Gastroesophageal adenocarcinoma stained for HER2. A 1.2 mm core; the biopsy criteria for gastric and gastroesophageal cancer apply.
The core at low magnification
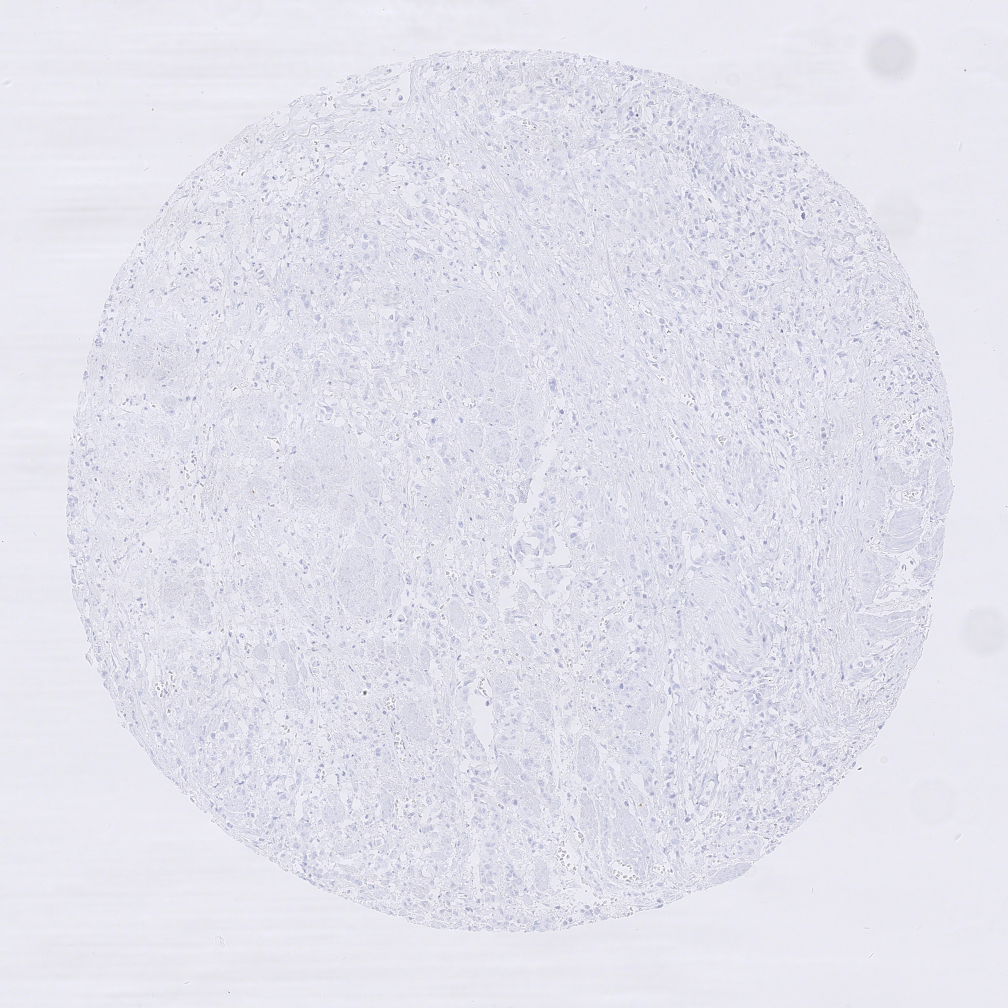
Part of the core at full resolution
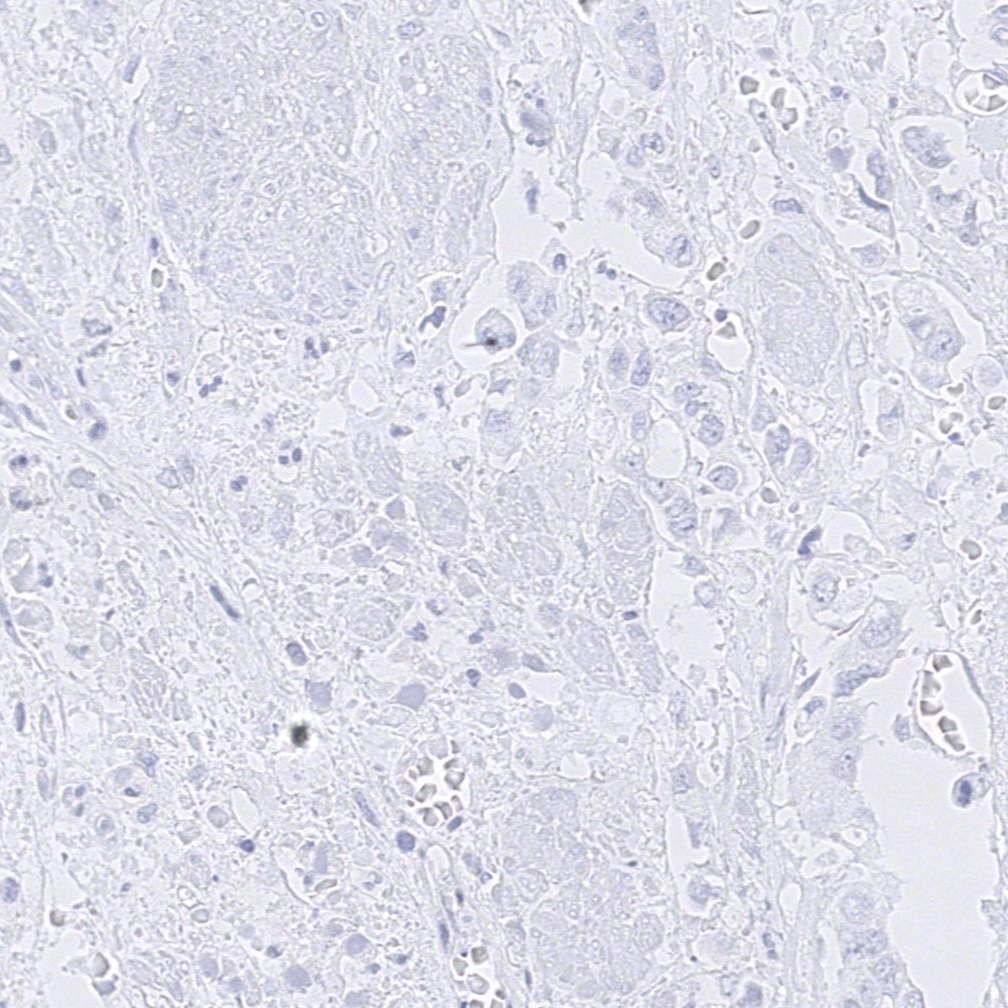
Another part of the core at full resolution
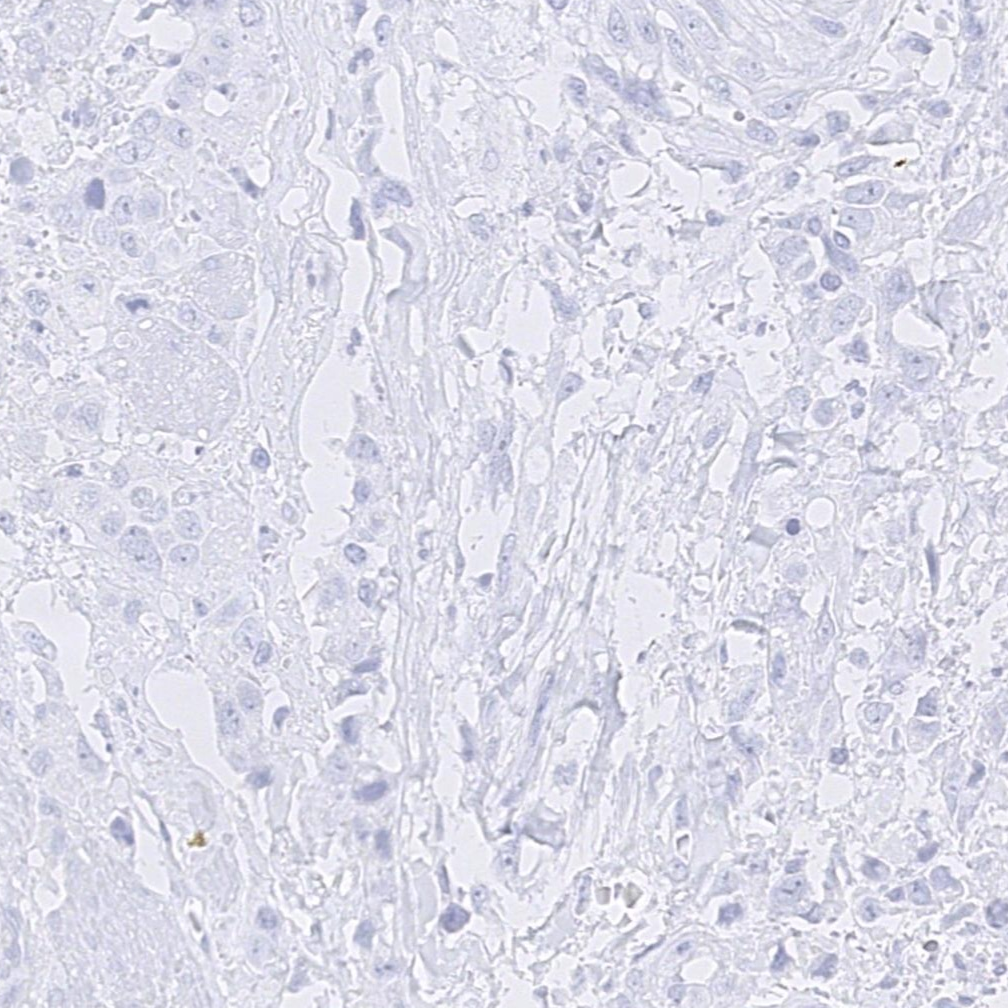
HER2 score: 0
Interpretation: negative